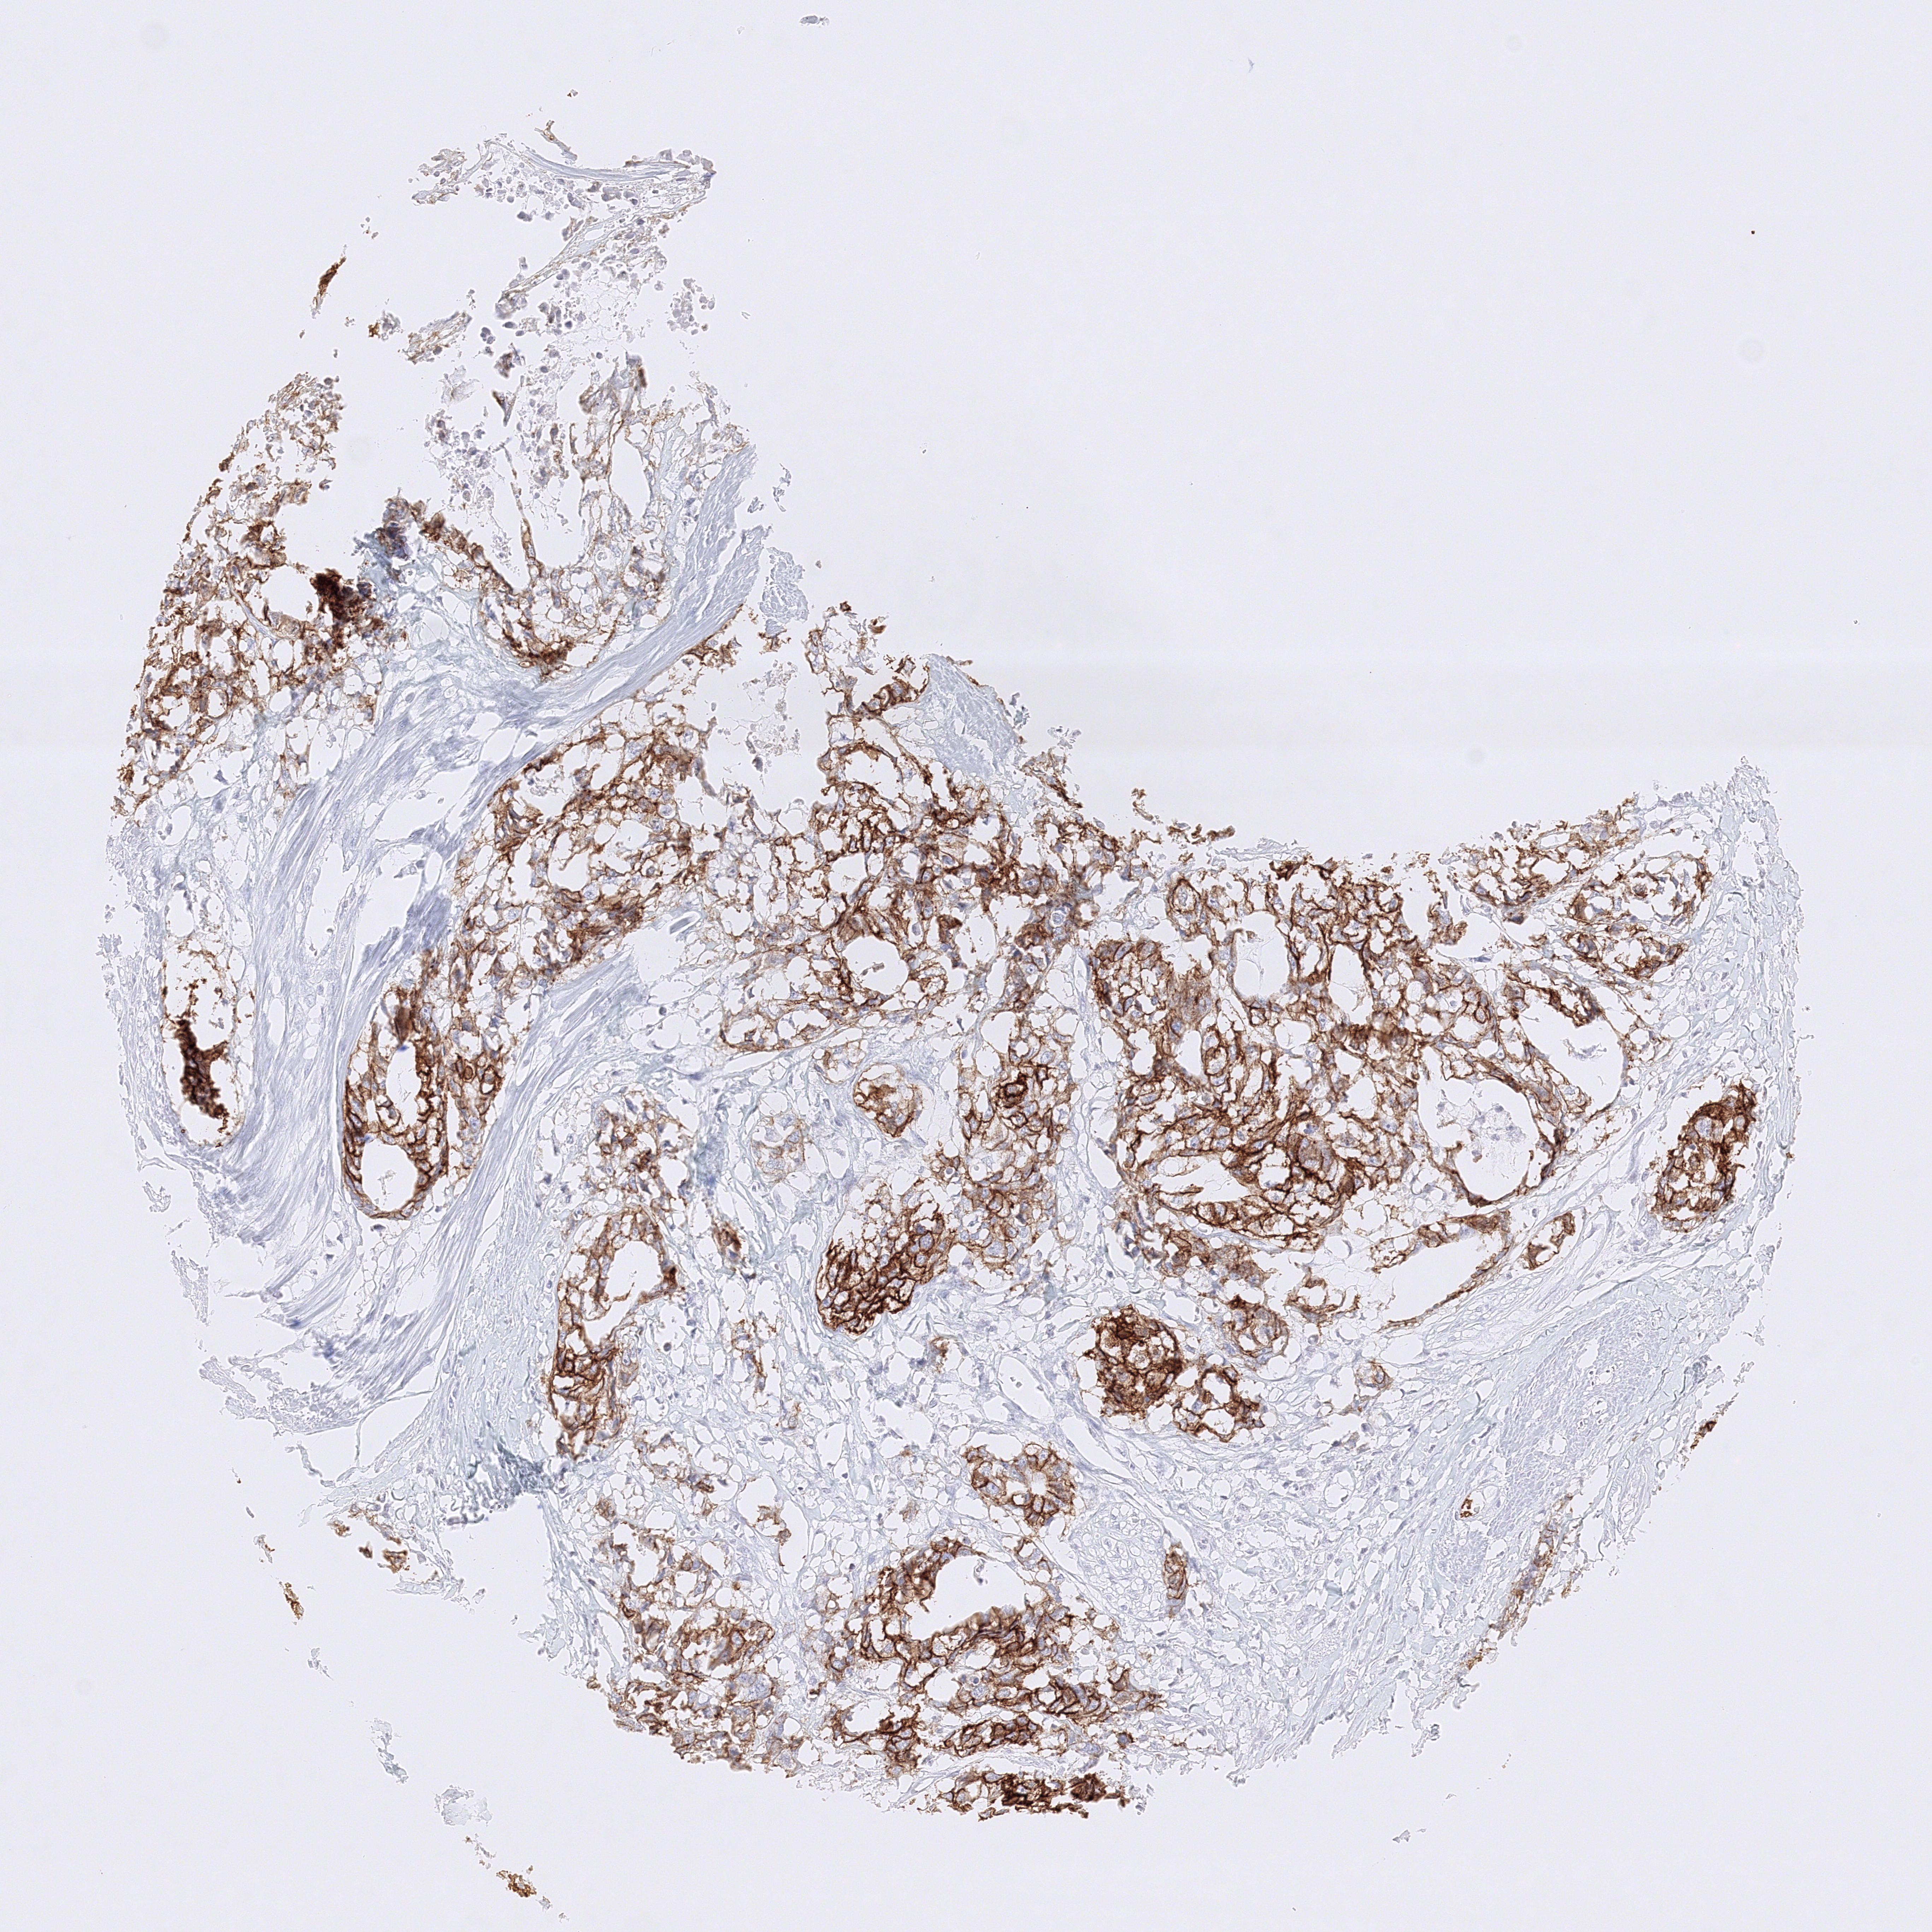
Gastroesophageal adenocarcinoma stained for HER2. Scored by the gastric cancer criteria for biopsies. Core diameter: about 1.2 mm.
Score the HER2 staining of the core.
Positive for HER2 by immunohistochemistry (score 3+).